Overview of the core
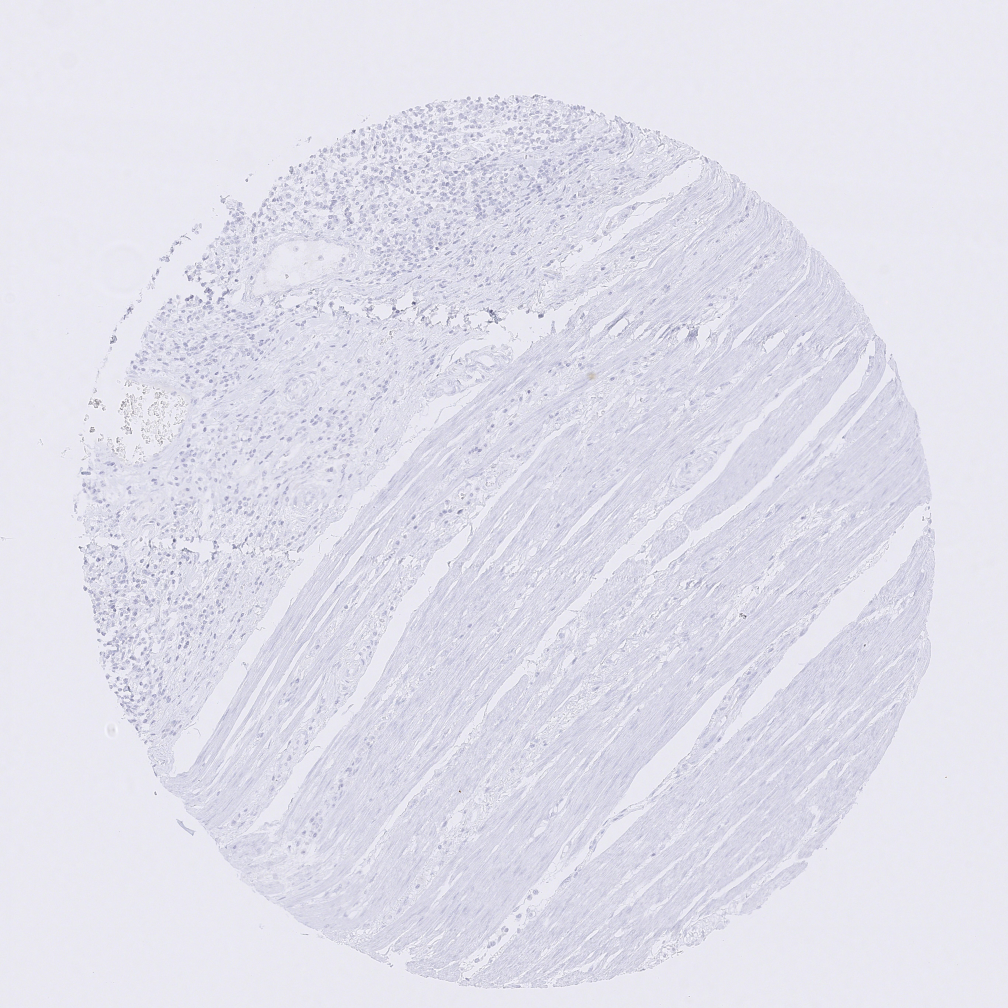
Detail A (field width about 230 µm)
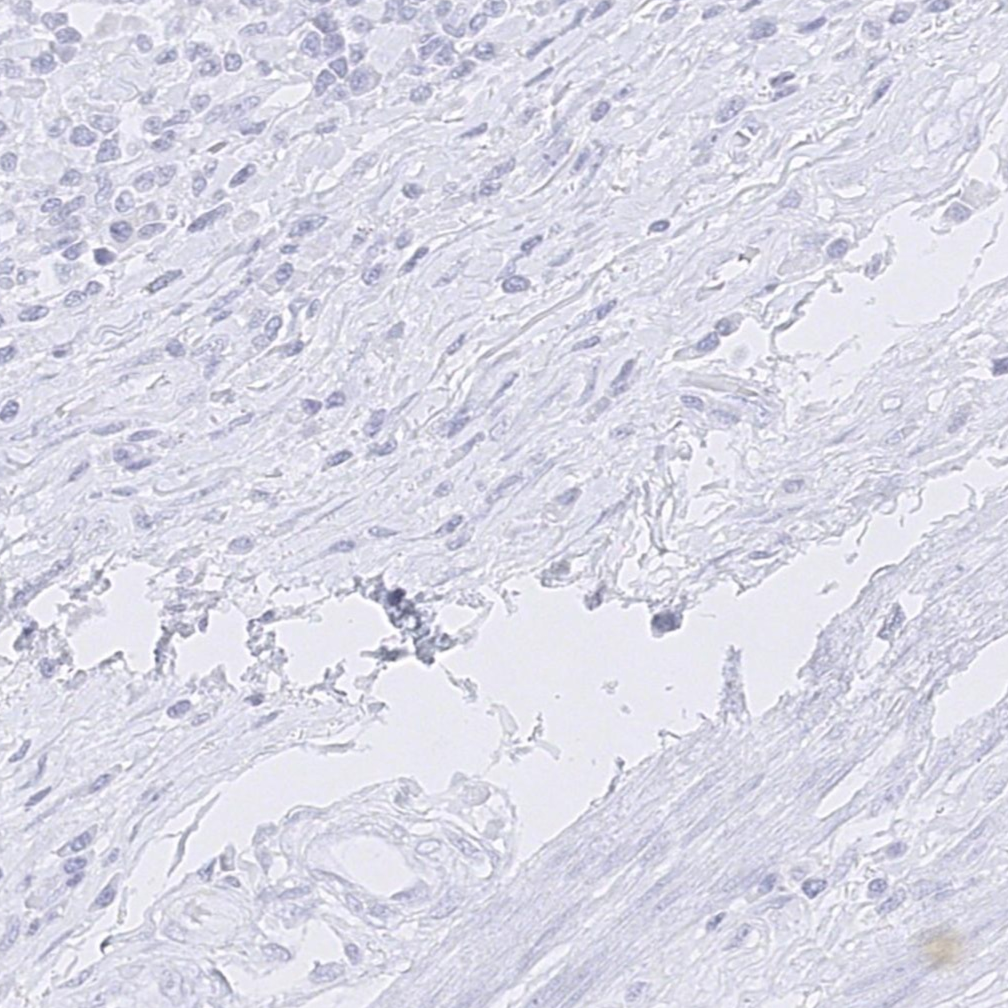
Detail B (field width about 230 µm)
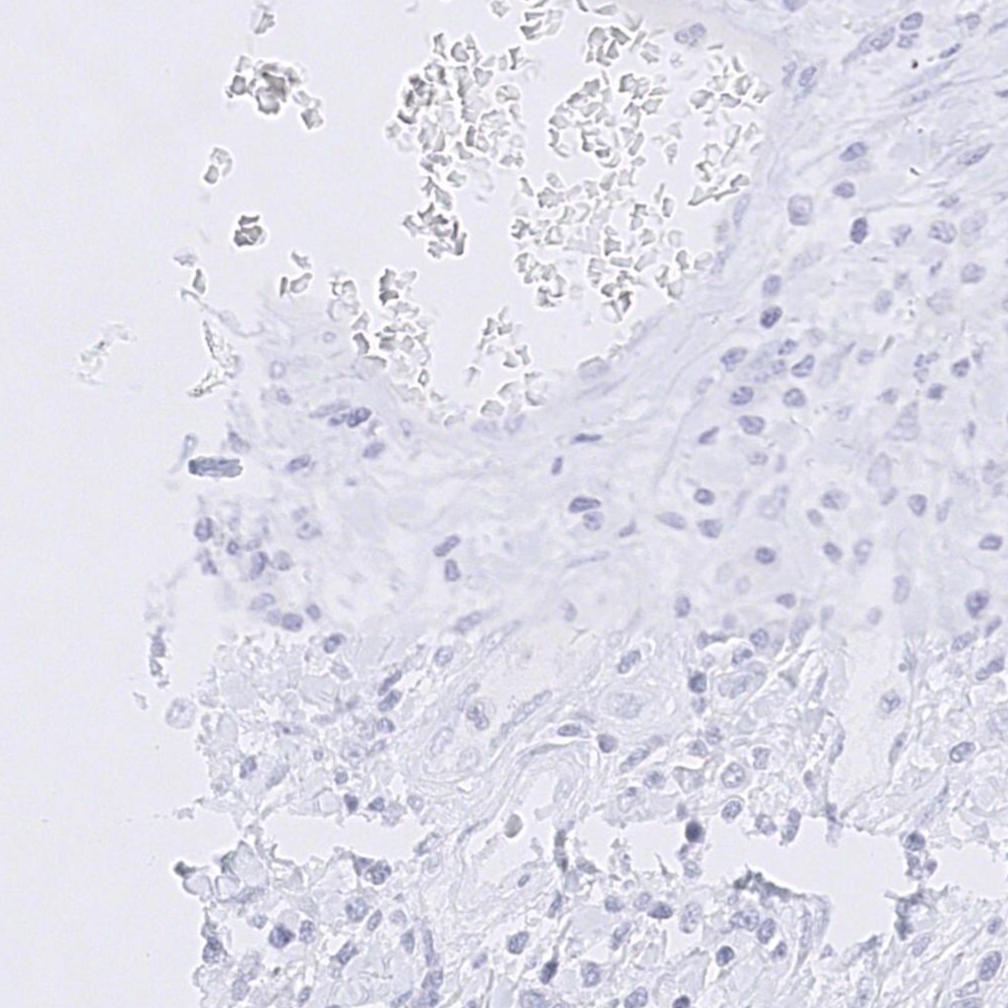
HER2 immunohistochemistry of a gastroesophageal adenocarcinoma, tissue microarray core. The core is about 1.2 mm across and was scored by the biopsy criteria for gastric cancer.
Score 0, which is negative.